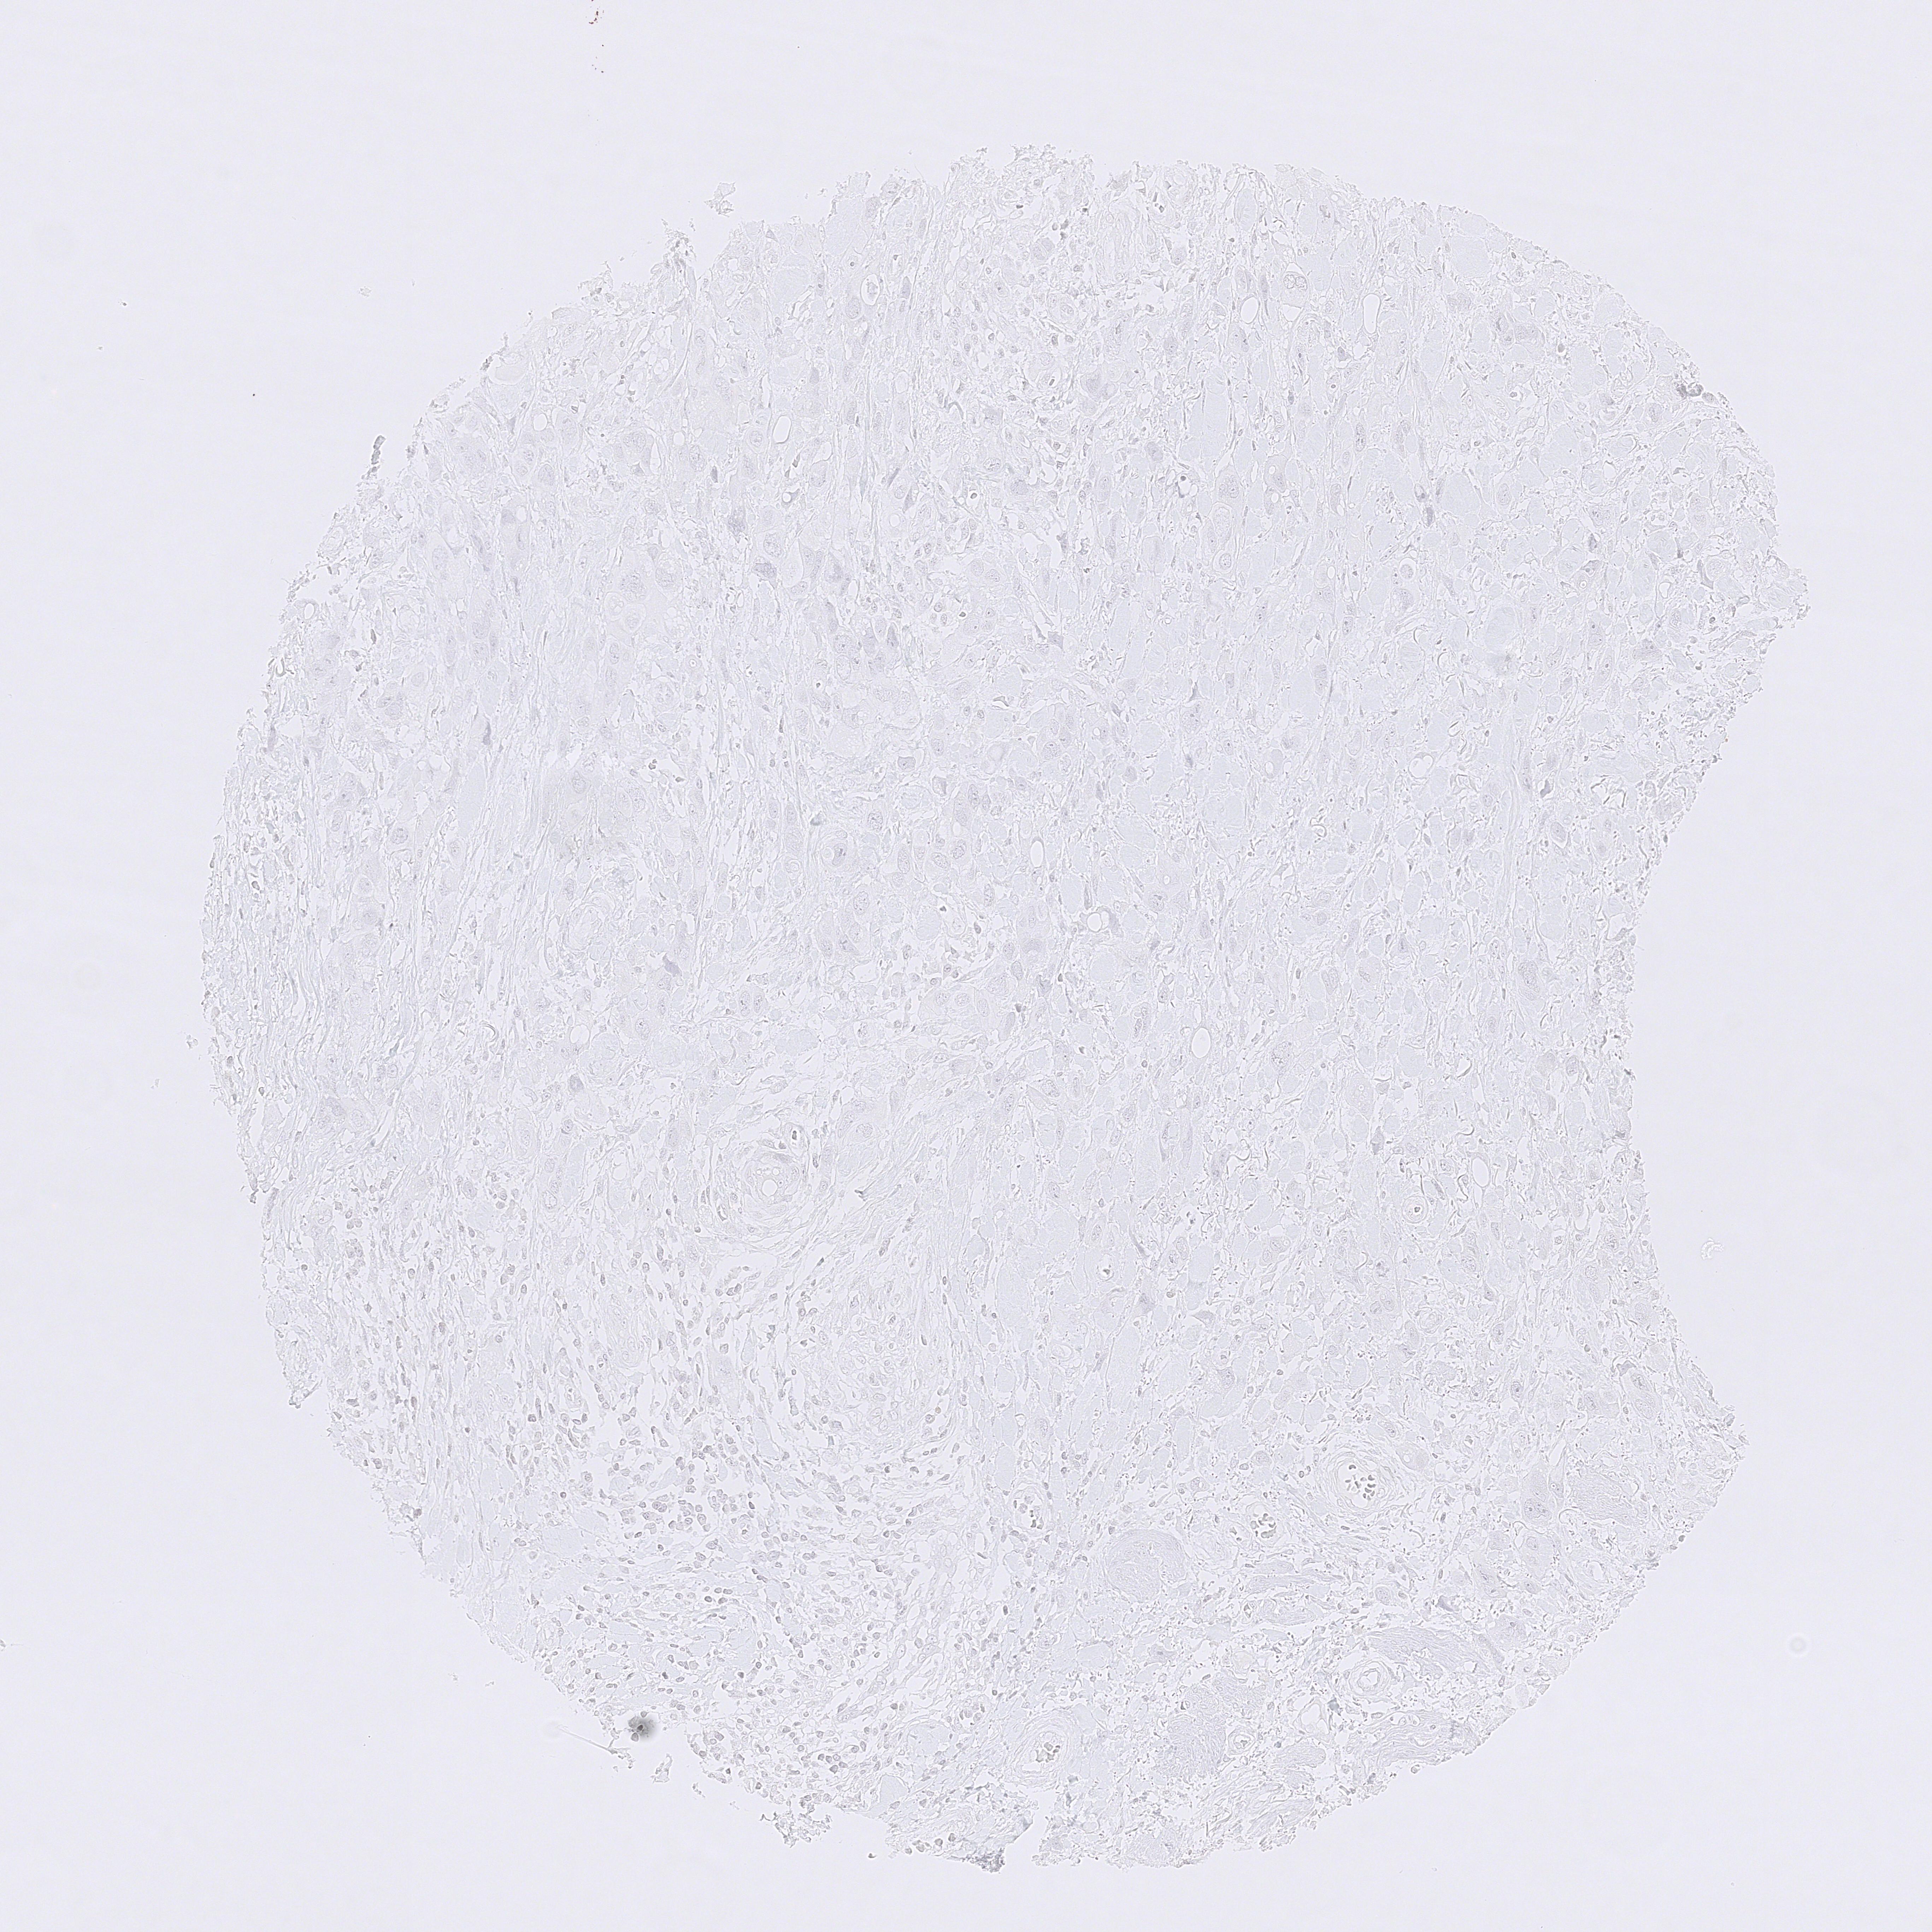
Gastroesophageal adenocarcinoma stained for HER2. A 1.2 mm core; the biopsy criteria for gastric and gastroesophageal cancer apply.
HER2 score 0, negative.